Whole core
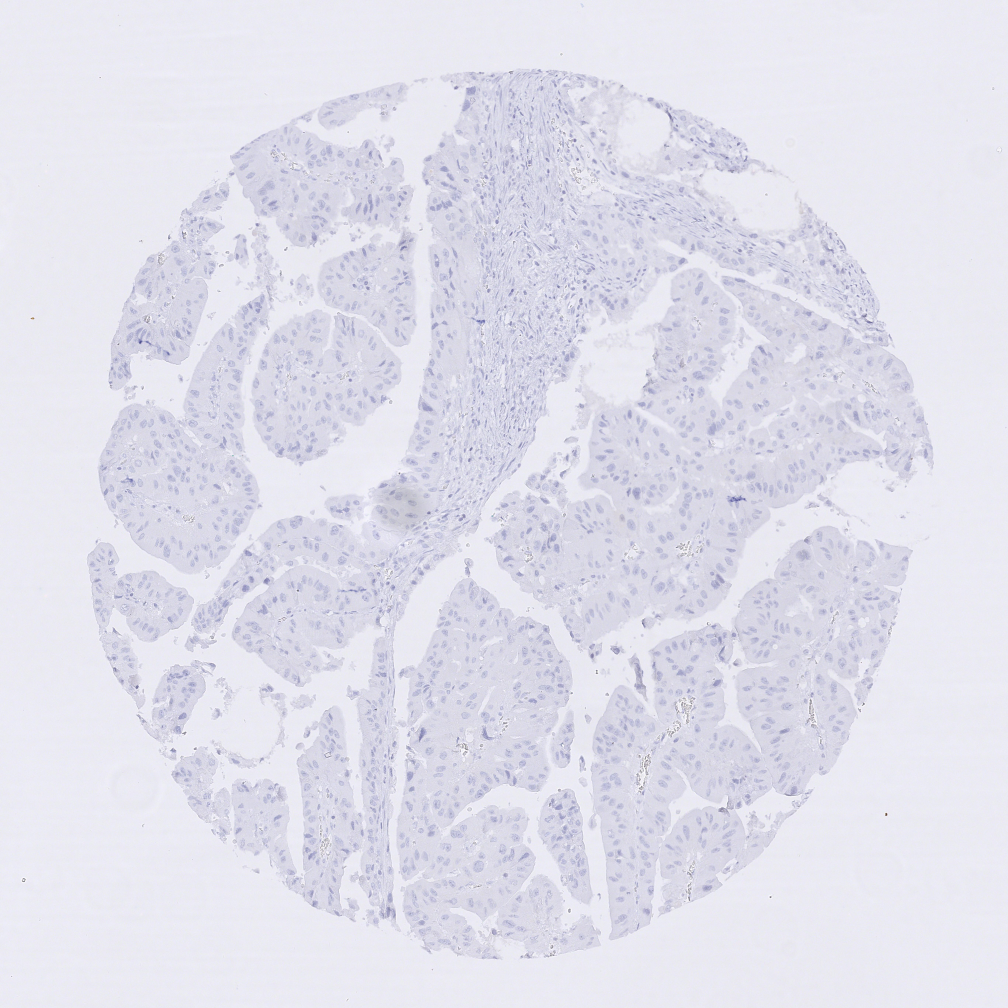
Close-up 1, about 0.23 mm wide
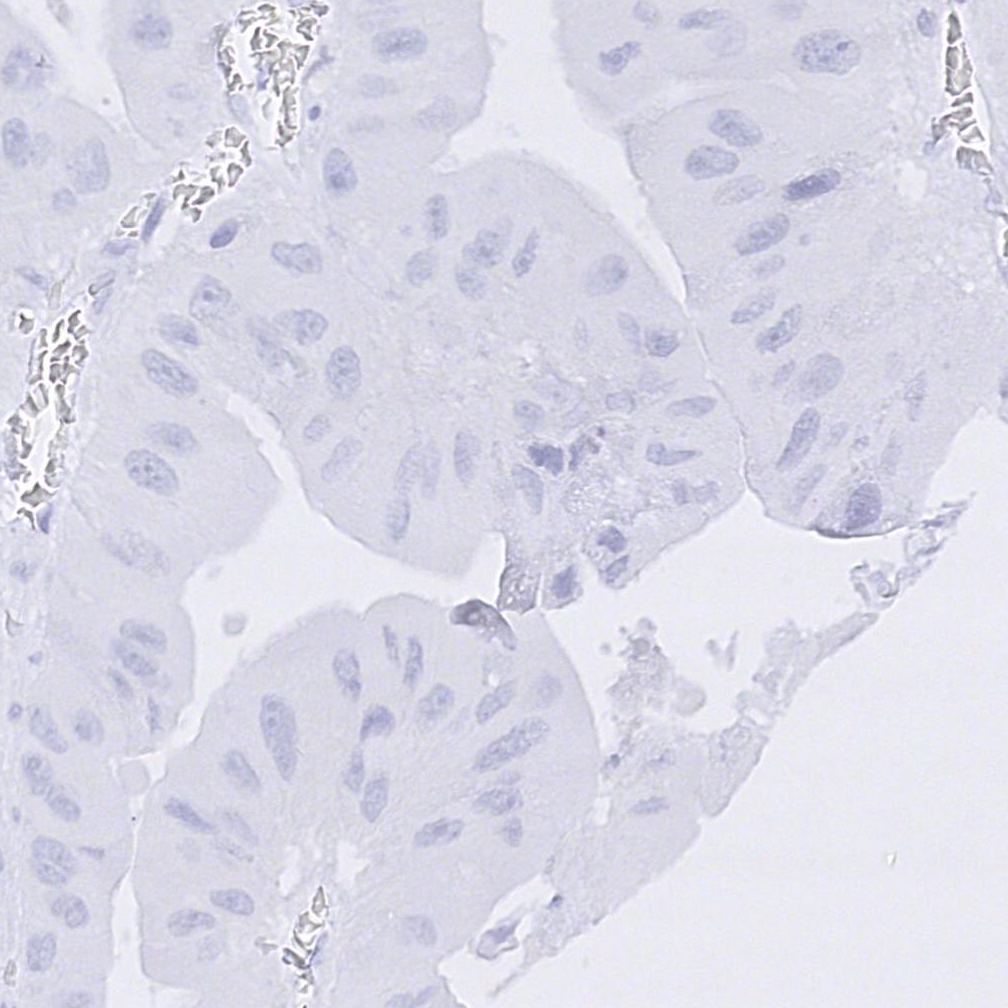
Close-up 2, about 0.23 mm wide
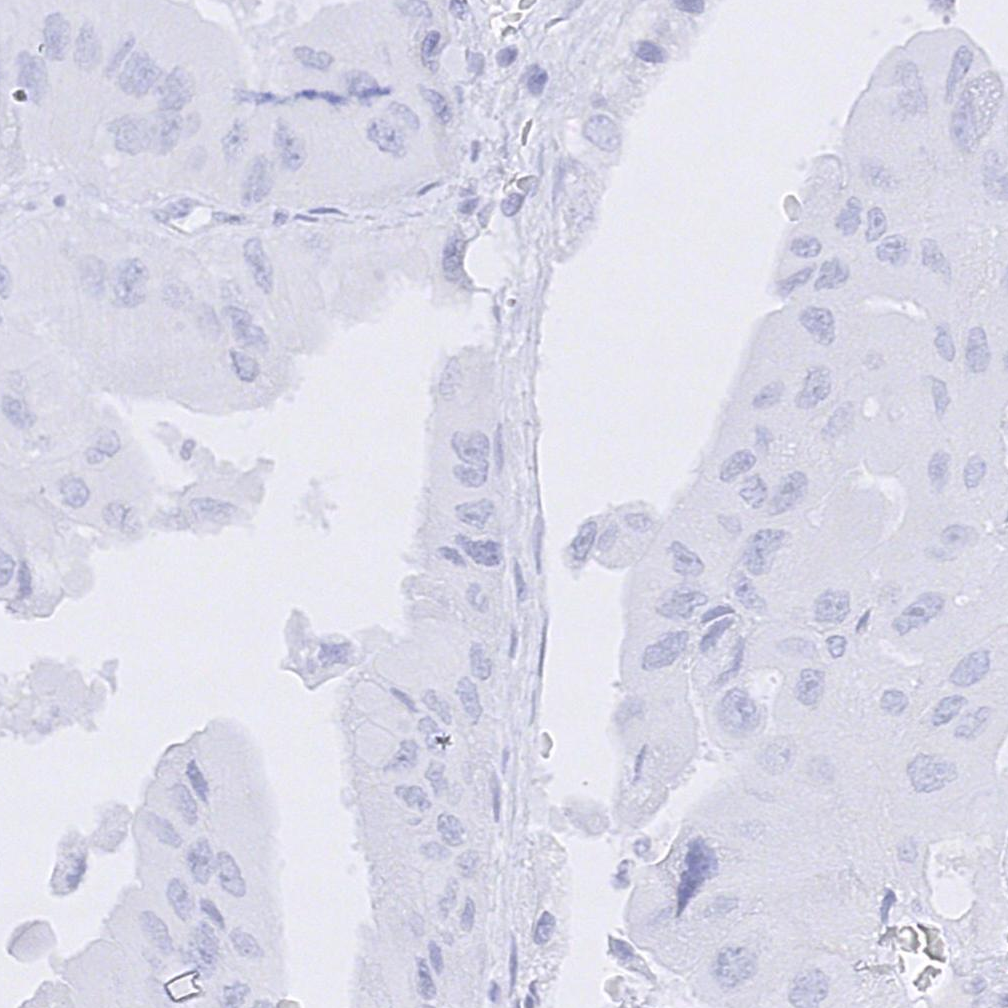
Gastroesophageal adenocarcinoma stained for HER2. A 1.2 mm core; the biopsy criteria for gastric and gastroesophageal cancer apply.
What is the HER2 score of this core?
Score 0, which is negative.